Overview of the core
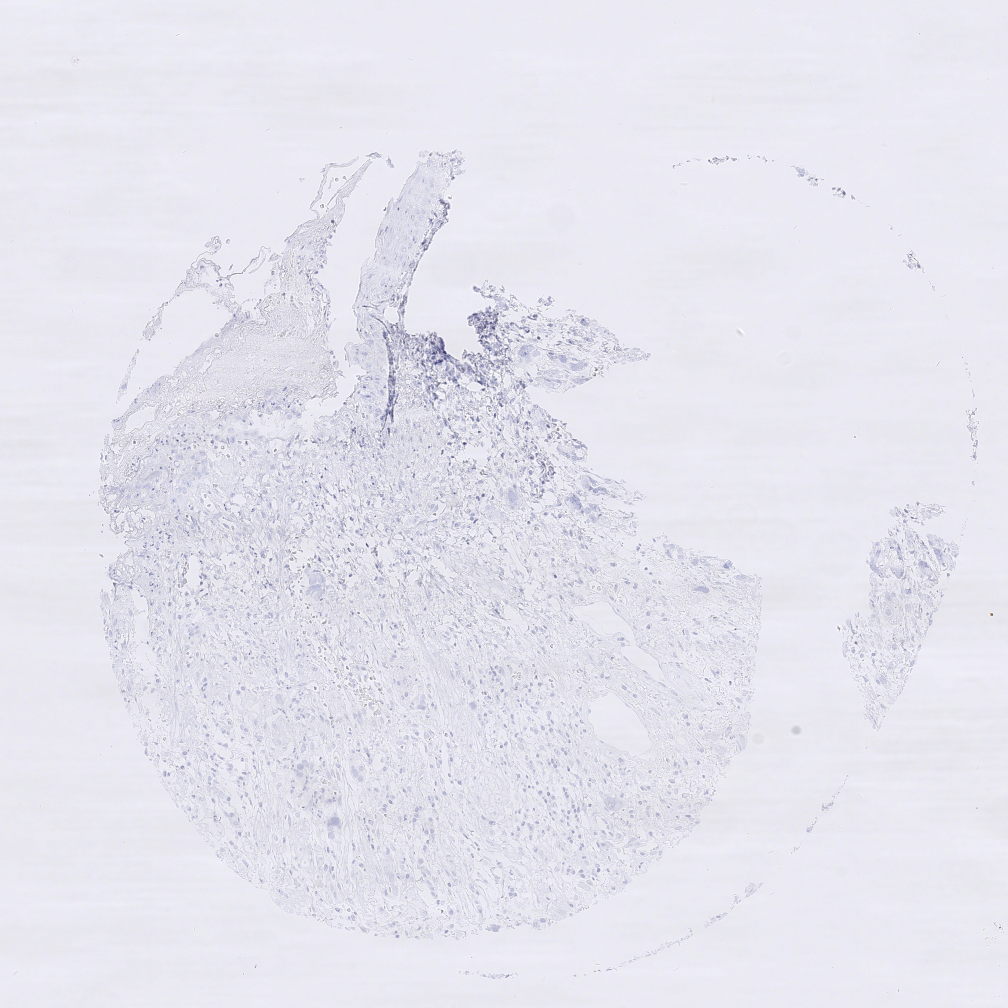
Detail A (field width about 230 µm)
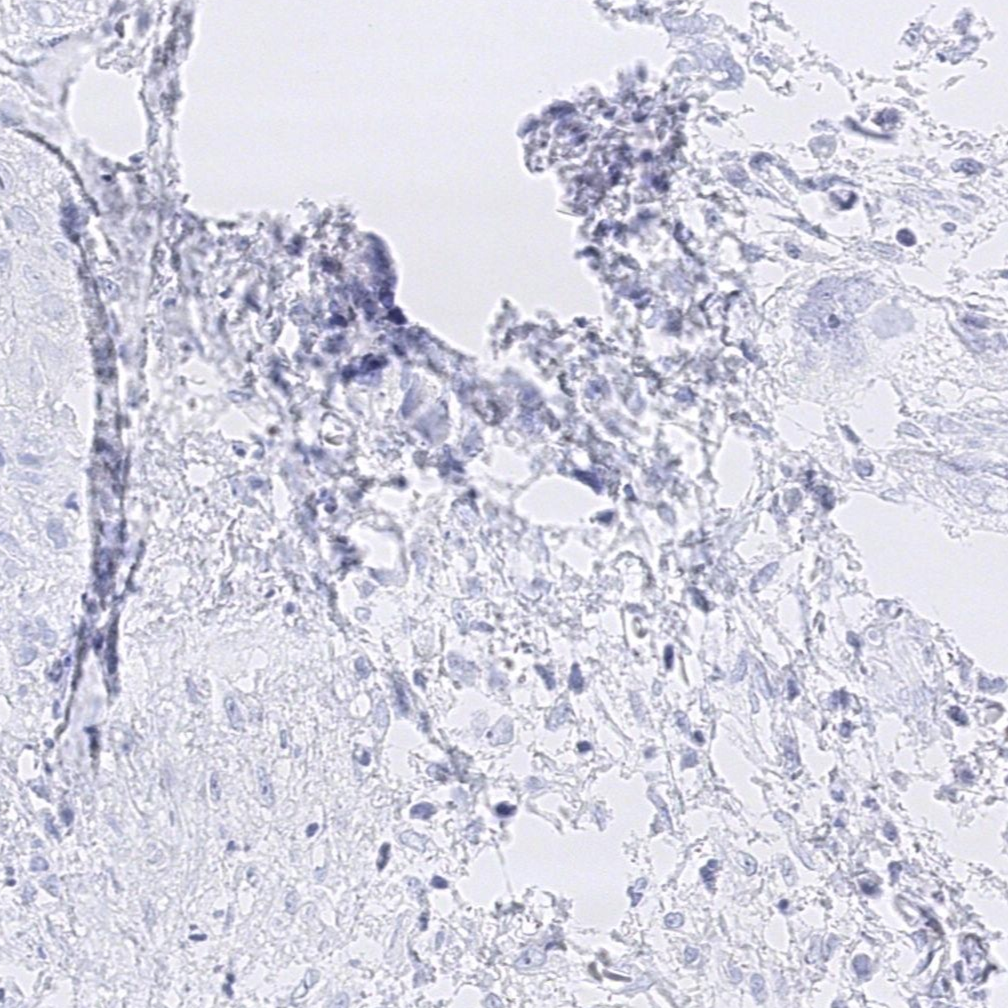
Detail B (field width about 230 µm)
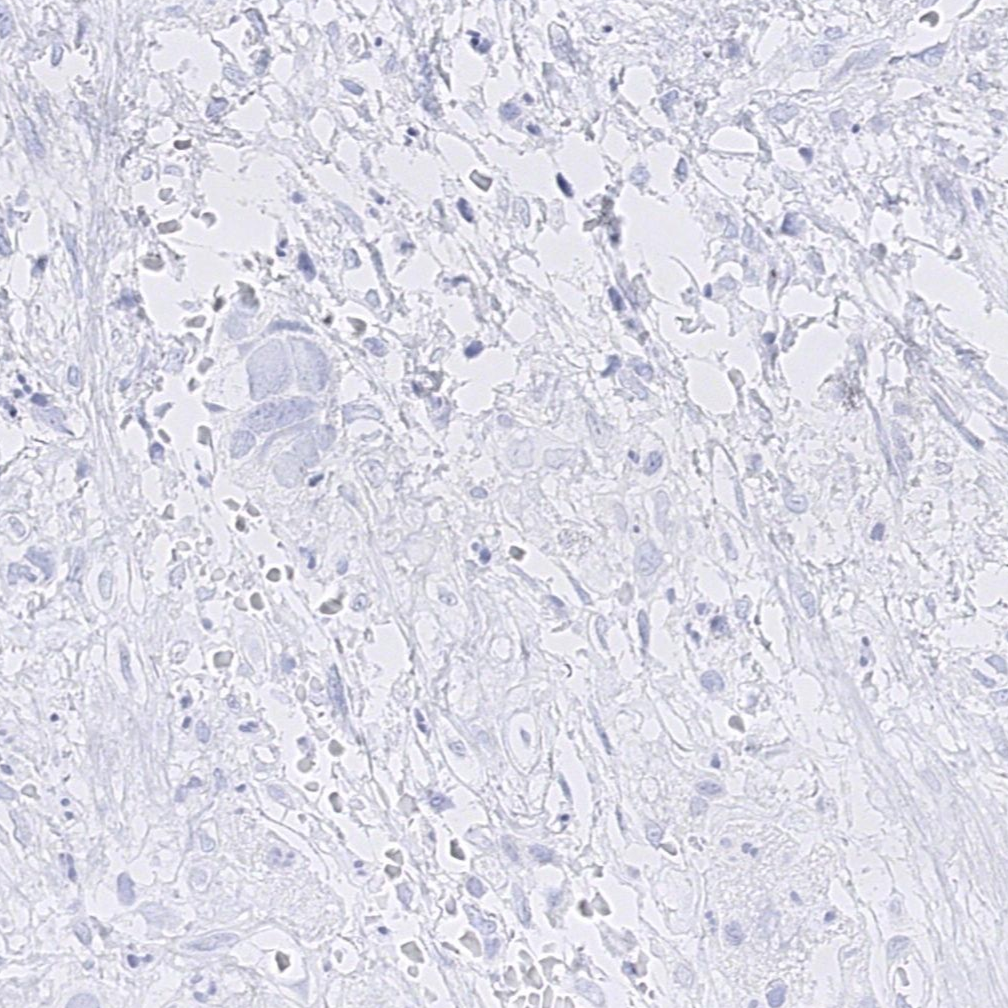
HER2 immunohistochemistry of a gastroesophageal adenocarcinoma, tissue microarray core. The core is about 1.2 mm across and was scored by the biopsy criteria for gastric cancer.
HER2 IHC score: 0, negative. This score means no membrane staining, or staining in fewer than 5 tumor cells.